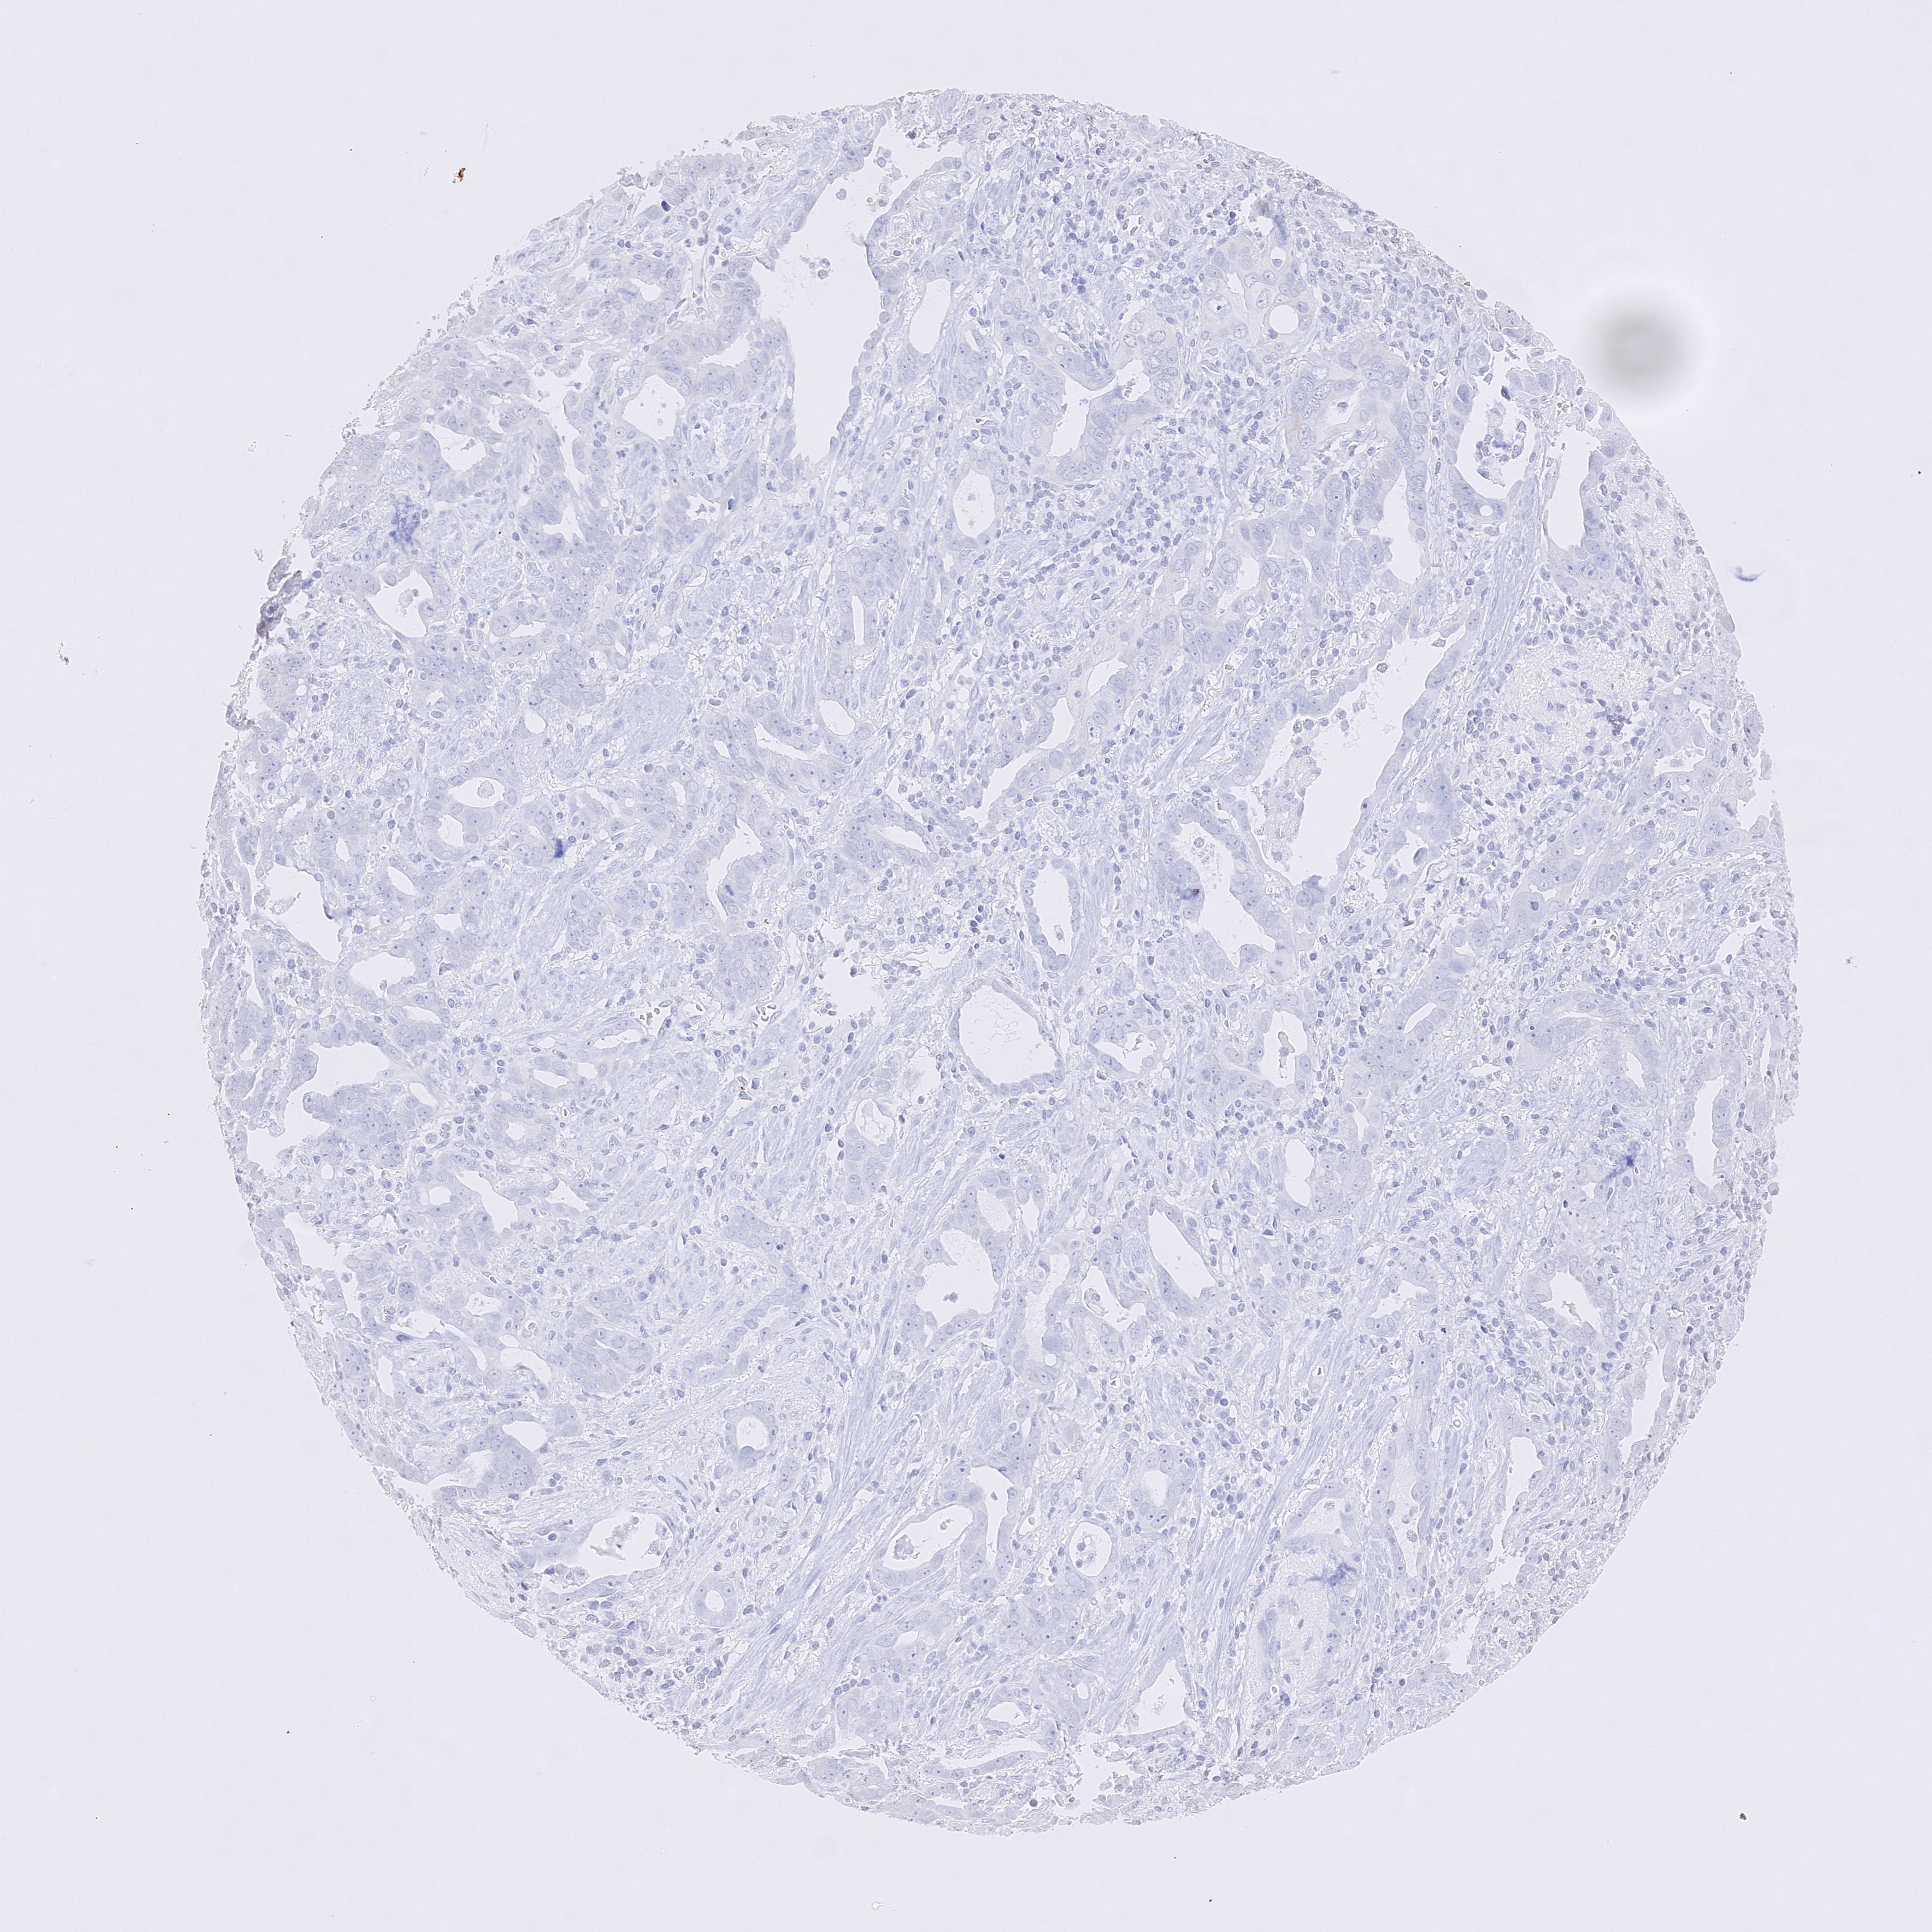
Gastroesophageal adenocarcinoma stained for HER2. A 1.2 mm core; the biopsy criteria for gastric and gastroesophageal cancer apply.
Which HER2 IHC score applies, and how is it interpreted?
Score 0, which is negative.